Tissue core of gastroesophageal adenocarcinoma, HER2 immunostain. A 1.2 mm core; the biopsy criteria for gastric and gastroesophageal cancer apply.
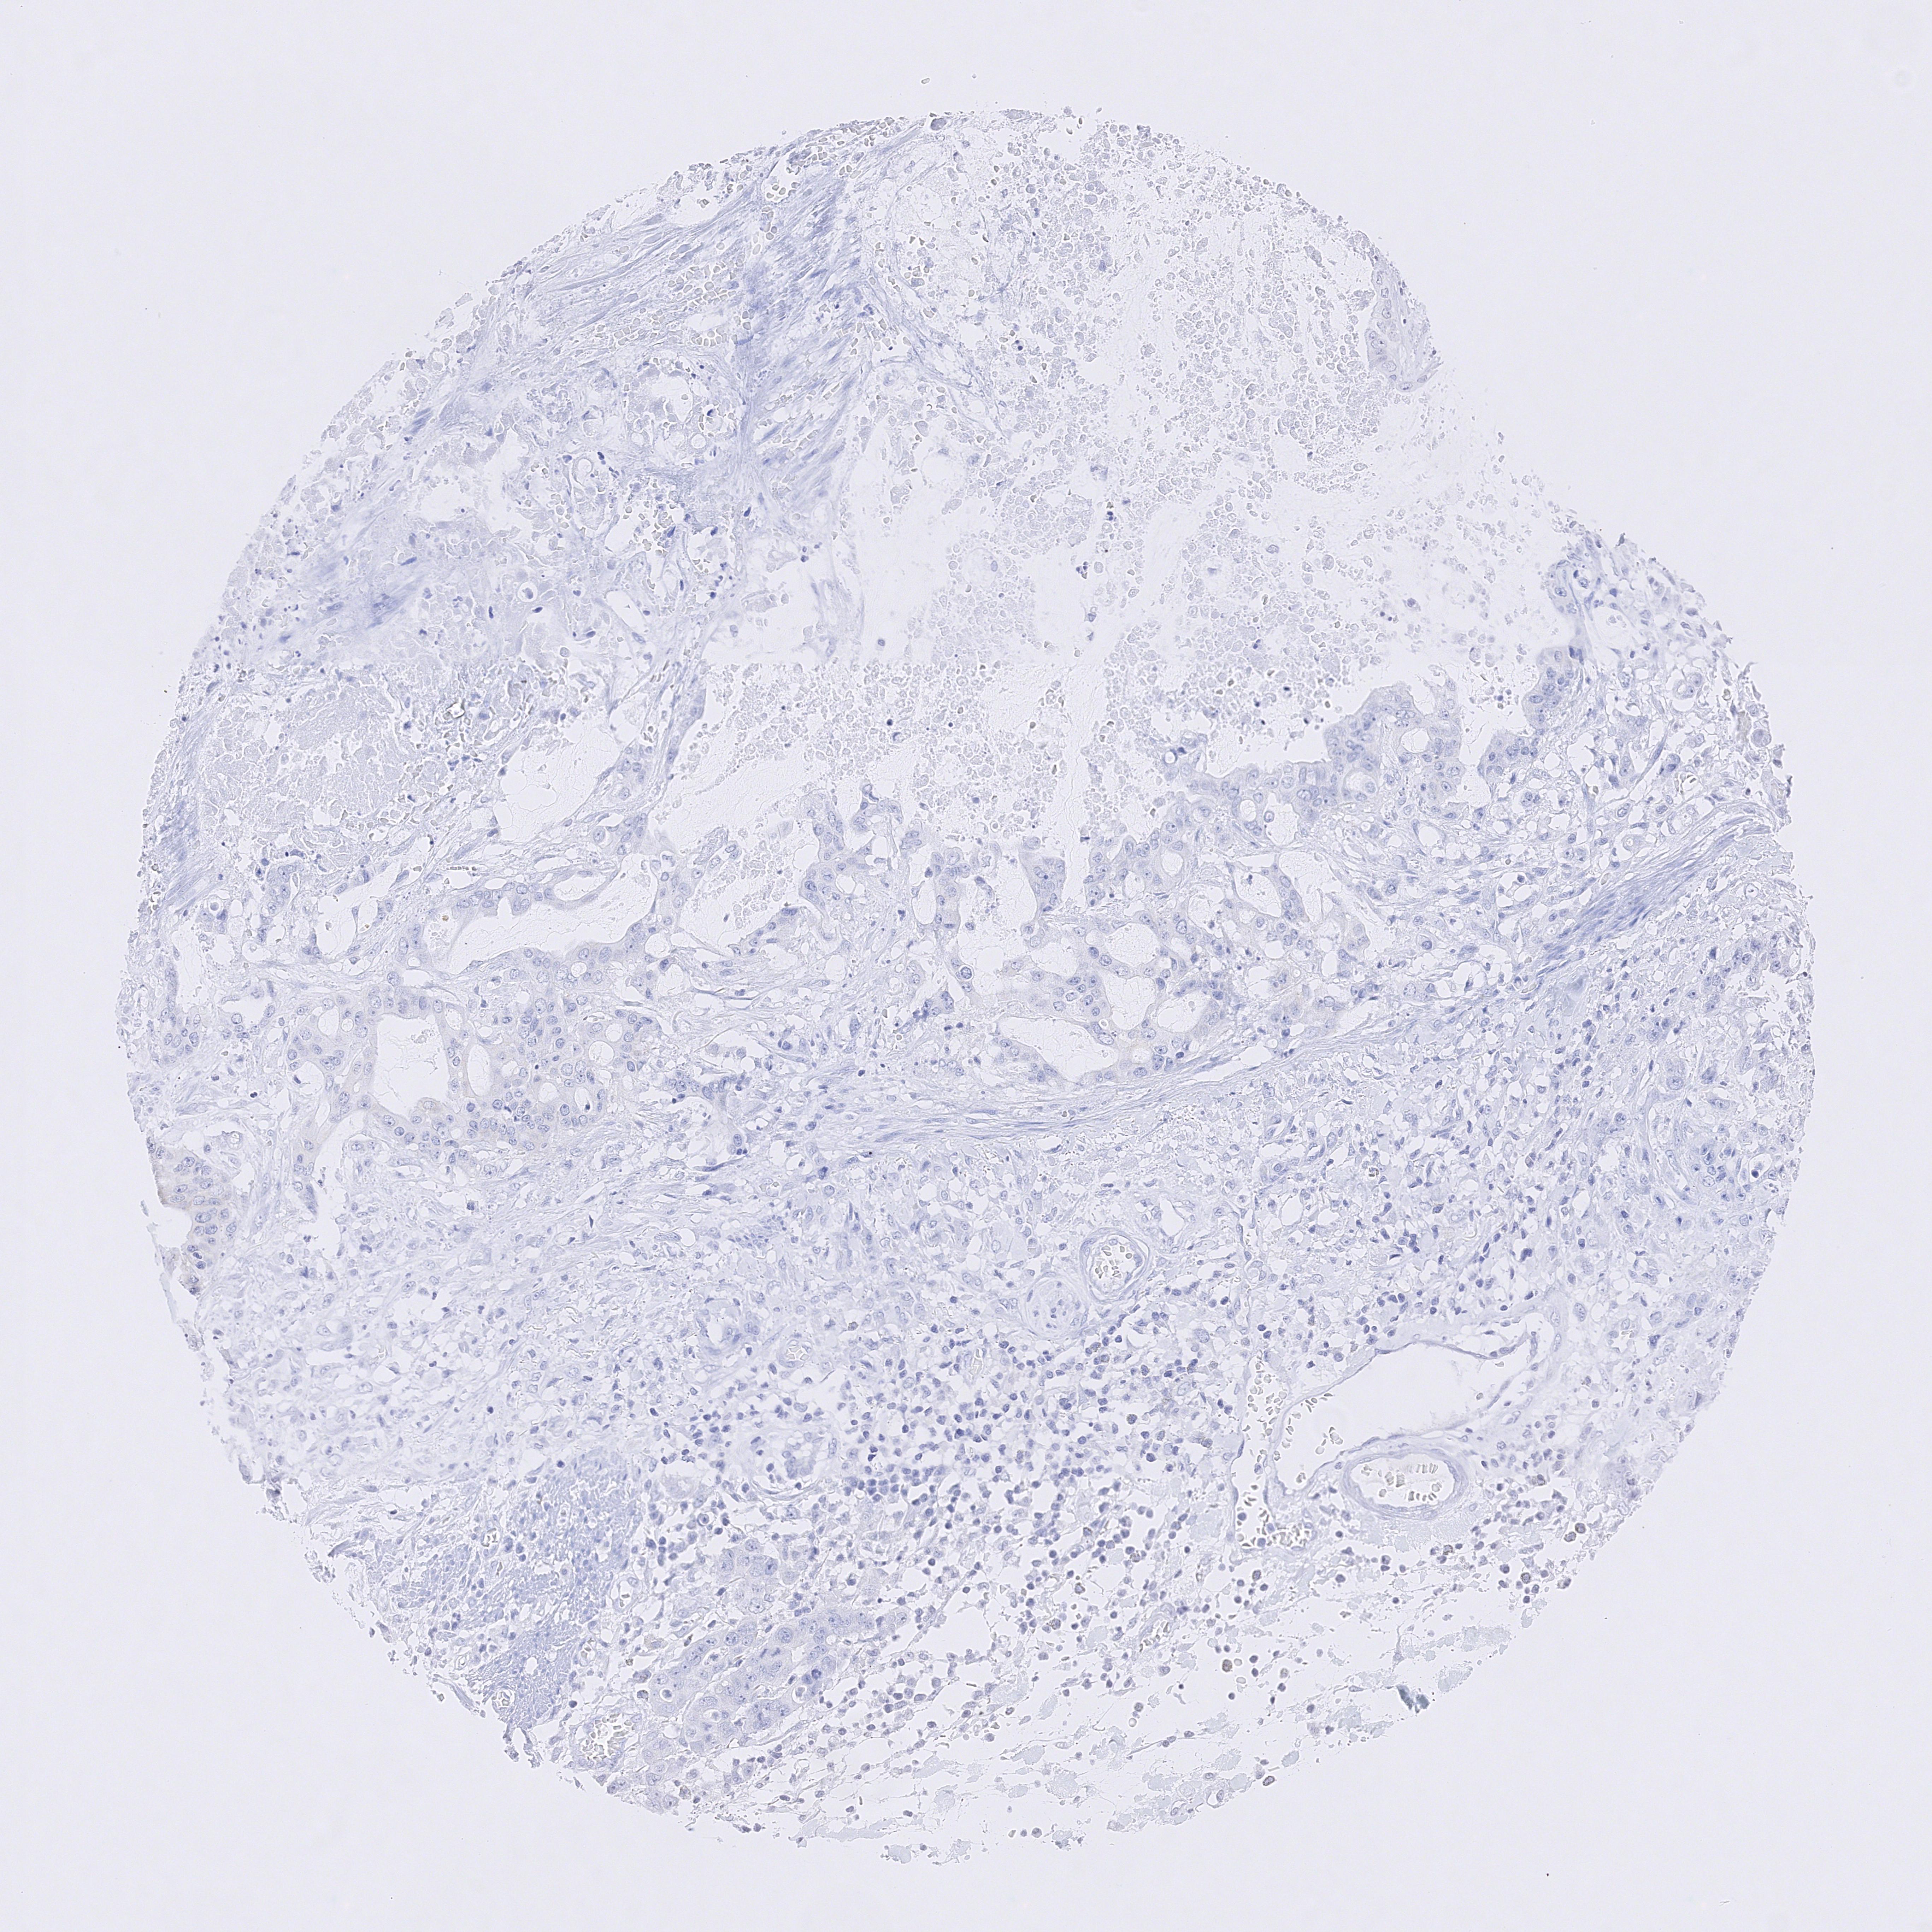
HER2 score: 0, negative. This score means no group of 5 or more tumor cells with membrane staining.